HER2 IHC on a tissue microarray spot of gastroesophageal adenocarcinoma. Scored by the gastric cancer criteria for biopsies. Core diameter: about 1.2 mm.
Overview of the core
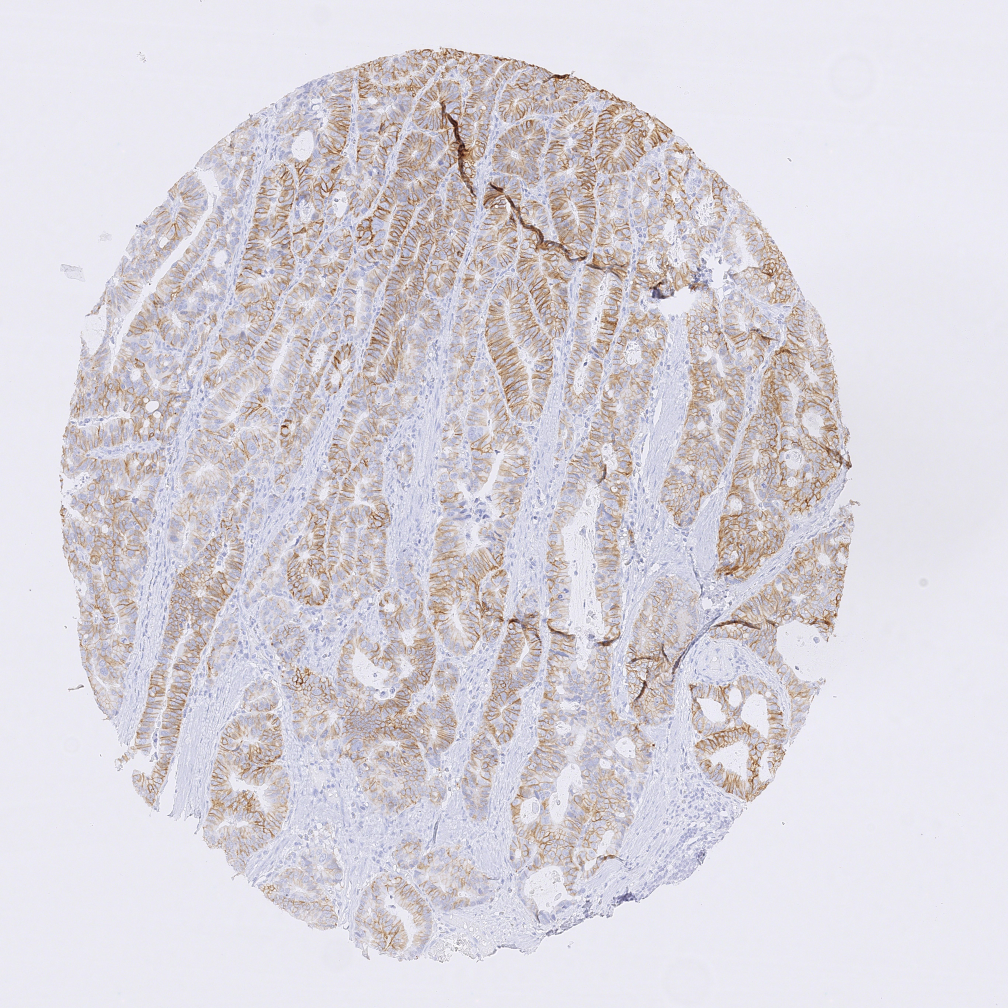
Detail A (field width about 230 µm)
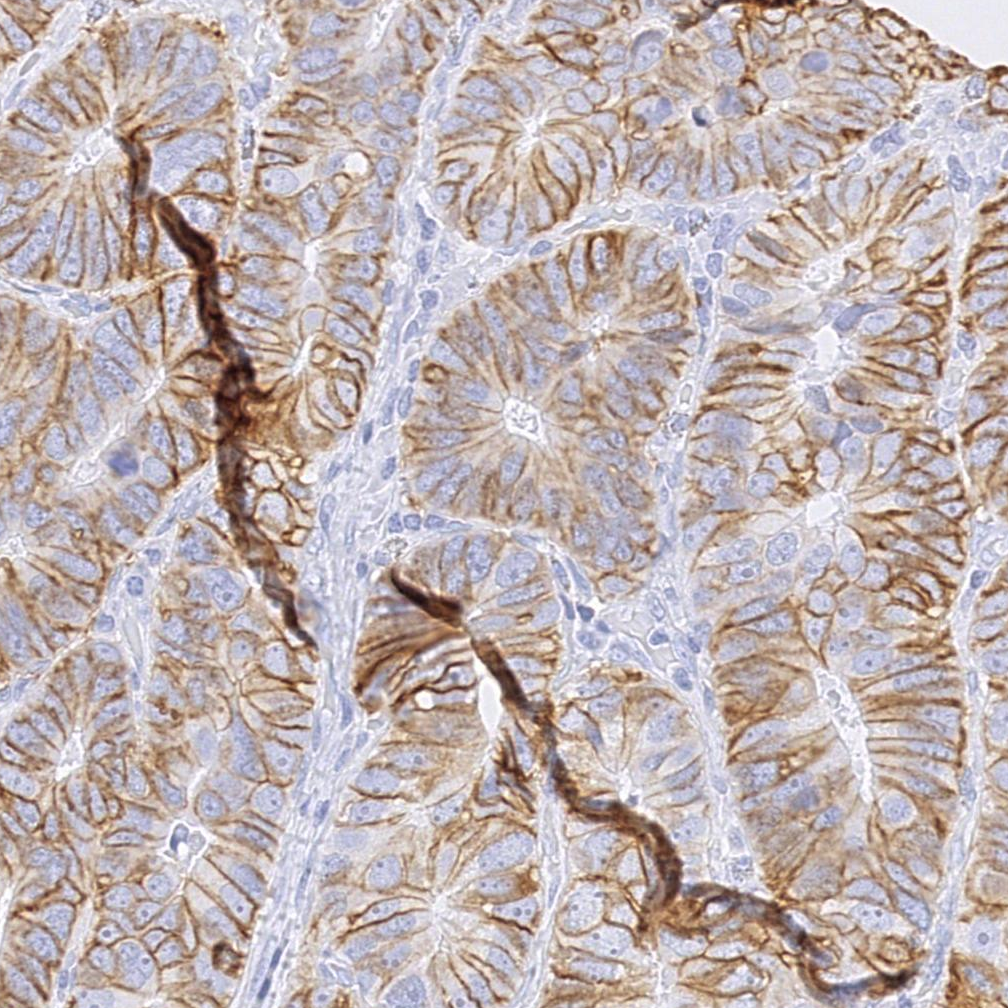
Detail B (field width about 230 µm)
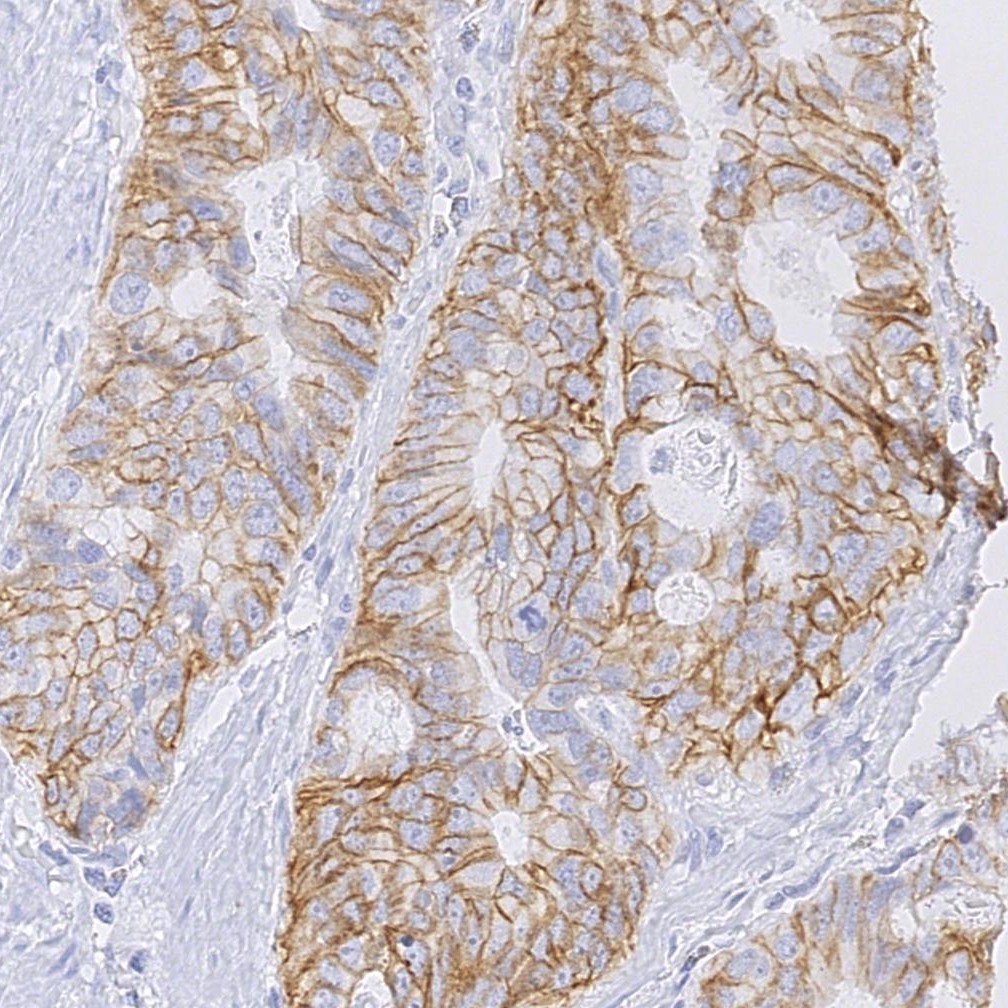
HER2 IHC score 2+, defined as weak to moderate complete, basolateral or lateral membrane staining in a group of at least 5 tumor cells. The result is equivocal.
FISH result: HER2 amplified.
Final HER2 status: positive.